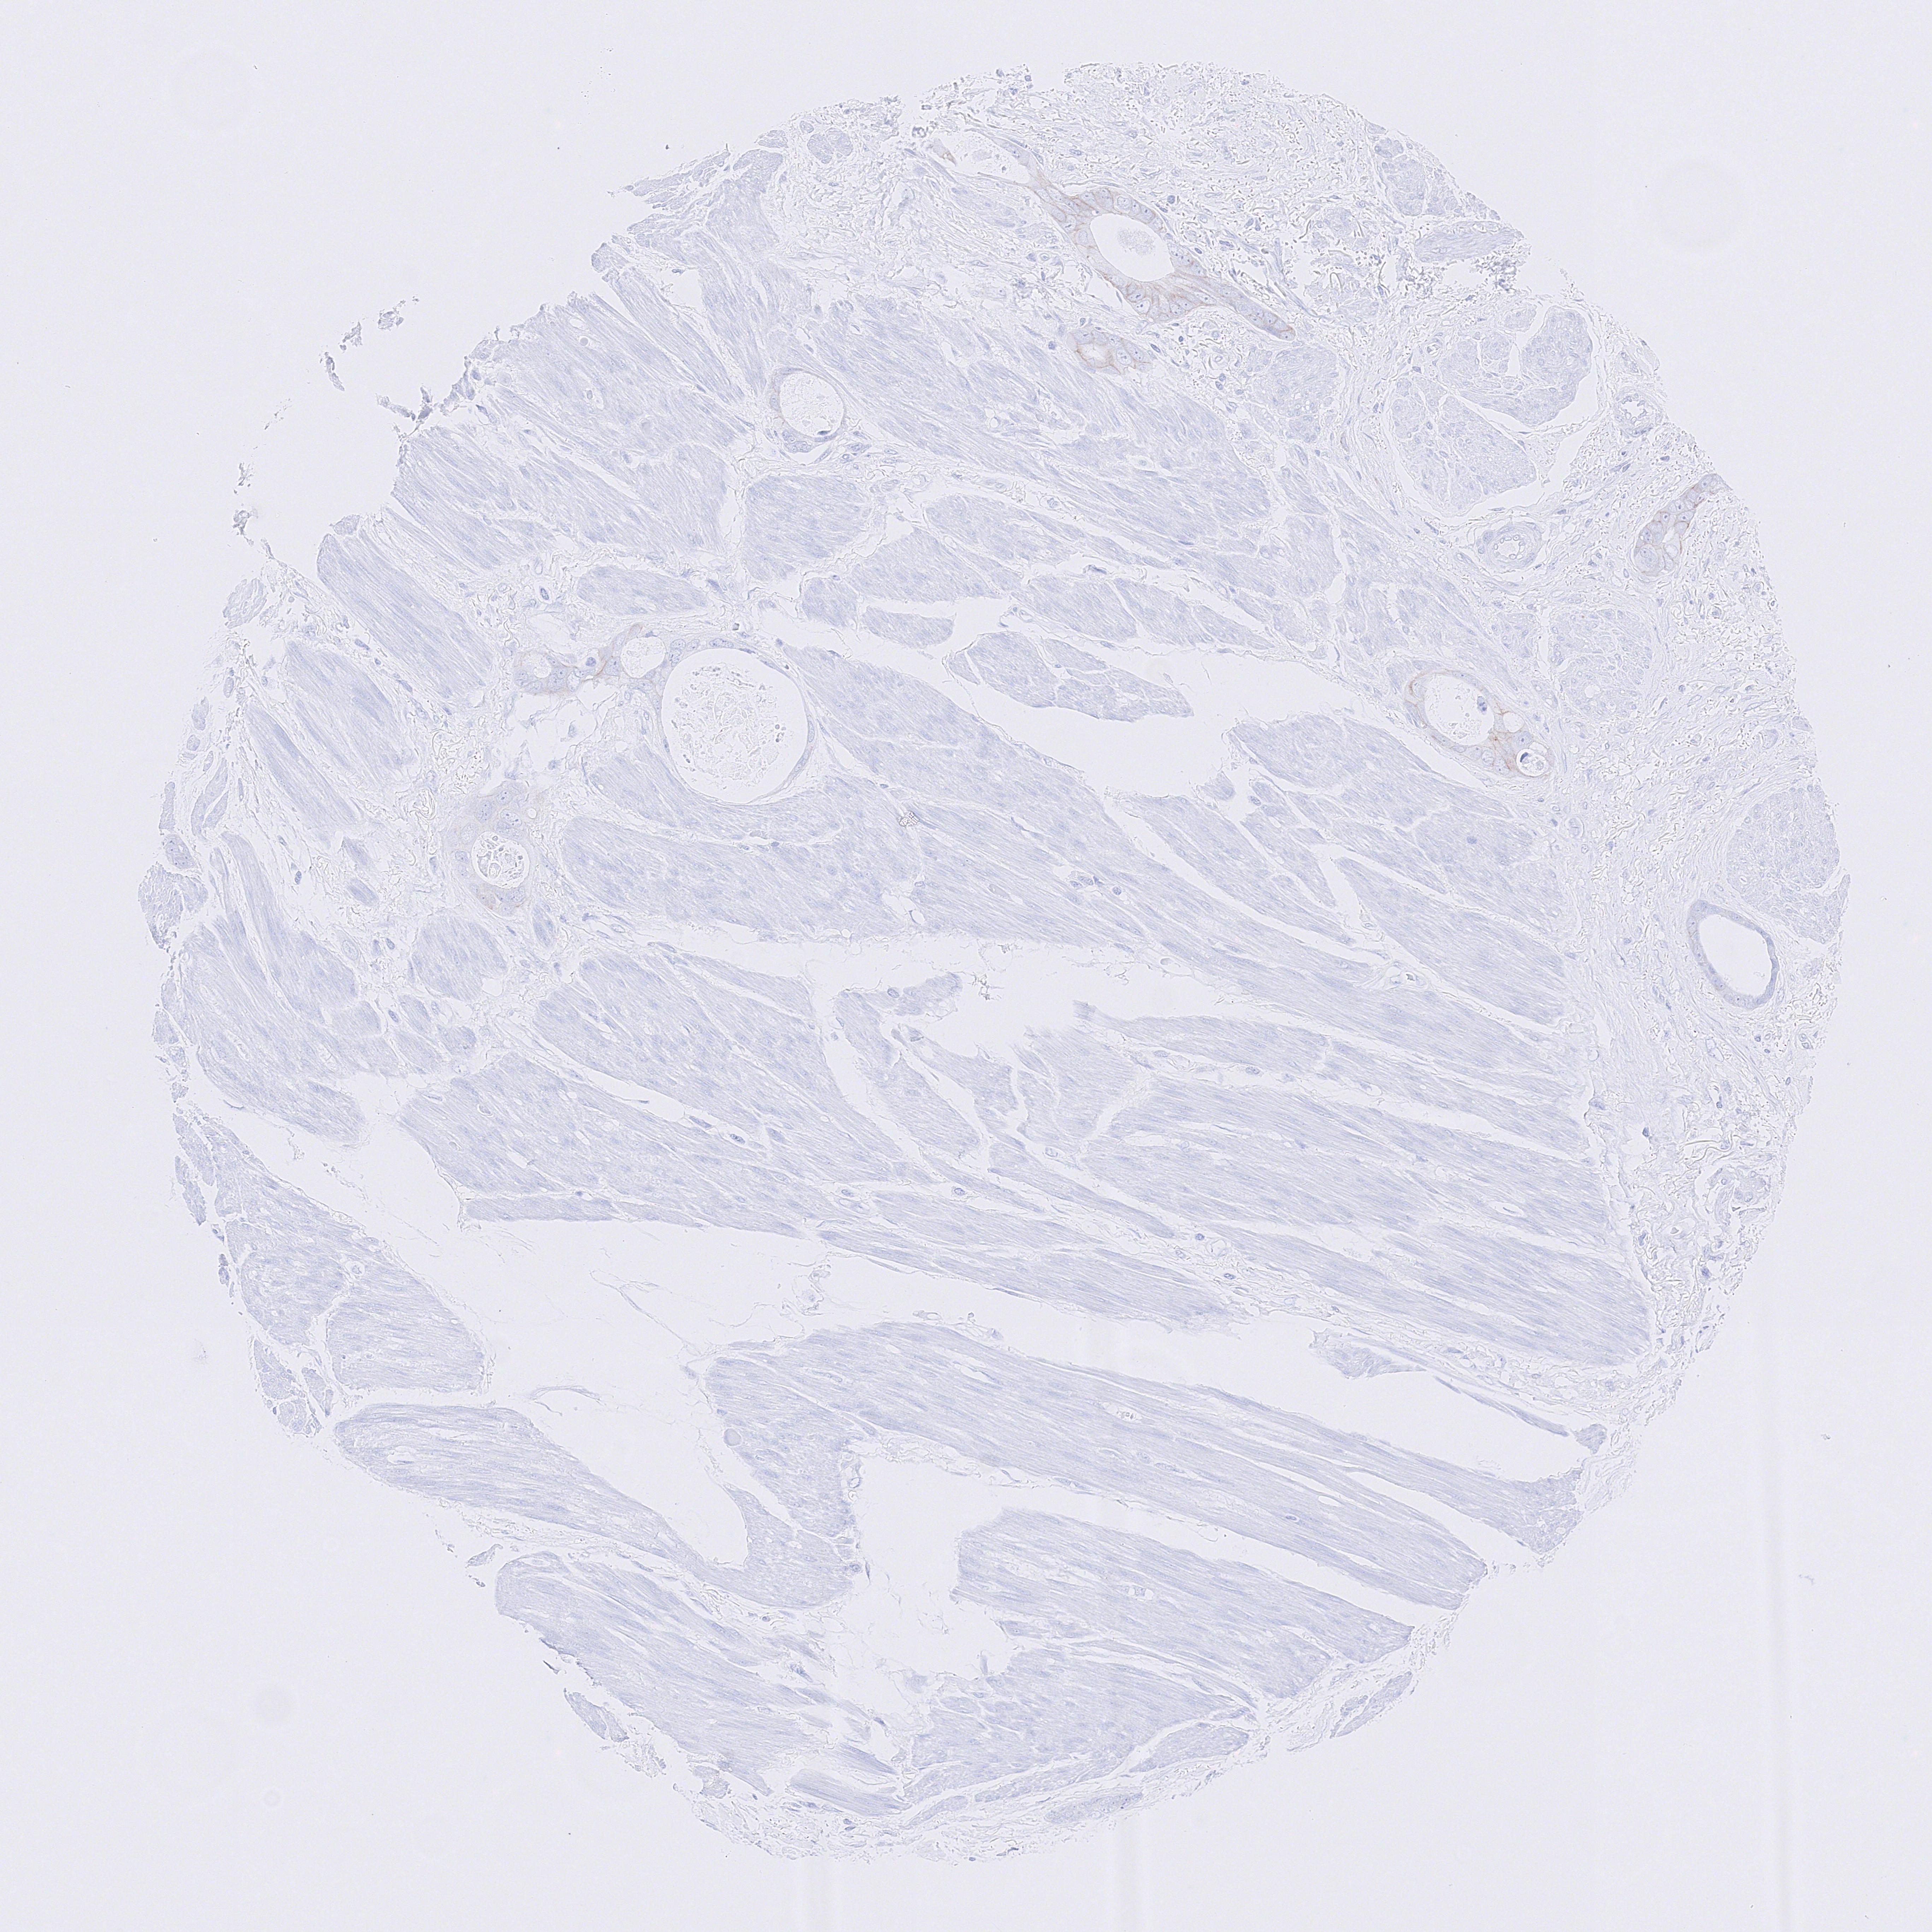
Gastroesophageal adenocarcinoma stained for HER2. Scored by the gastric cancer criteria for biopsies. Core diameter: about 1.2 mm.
IHC score 2+, equivocal.
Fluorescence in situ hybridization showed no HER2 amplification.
IHC 2+ with this result gives a final HER2 status of negative.